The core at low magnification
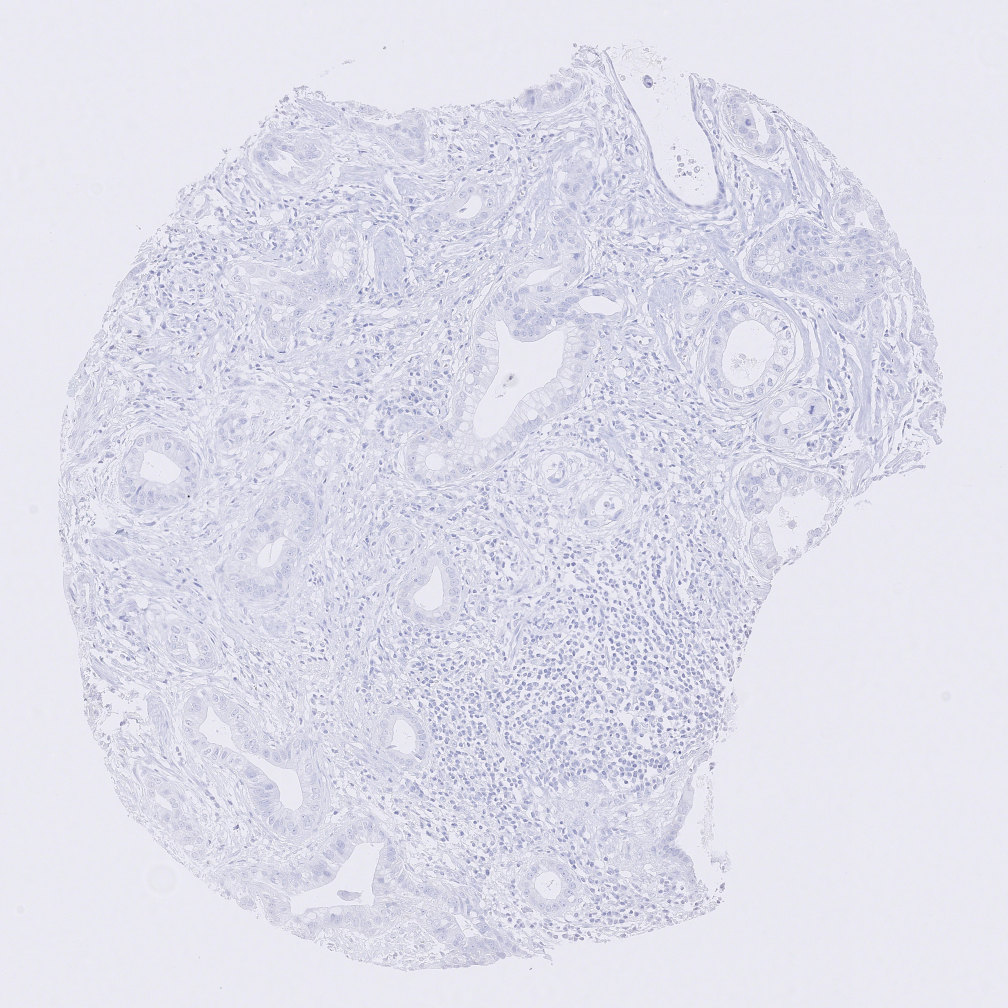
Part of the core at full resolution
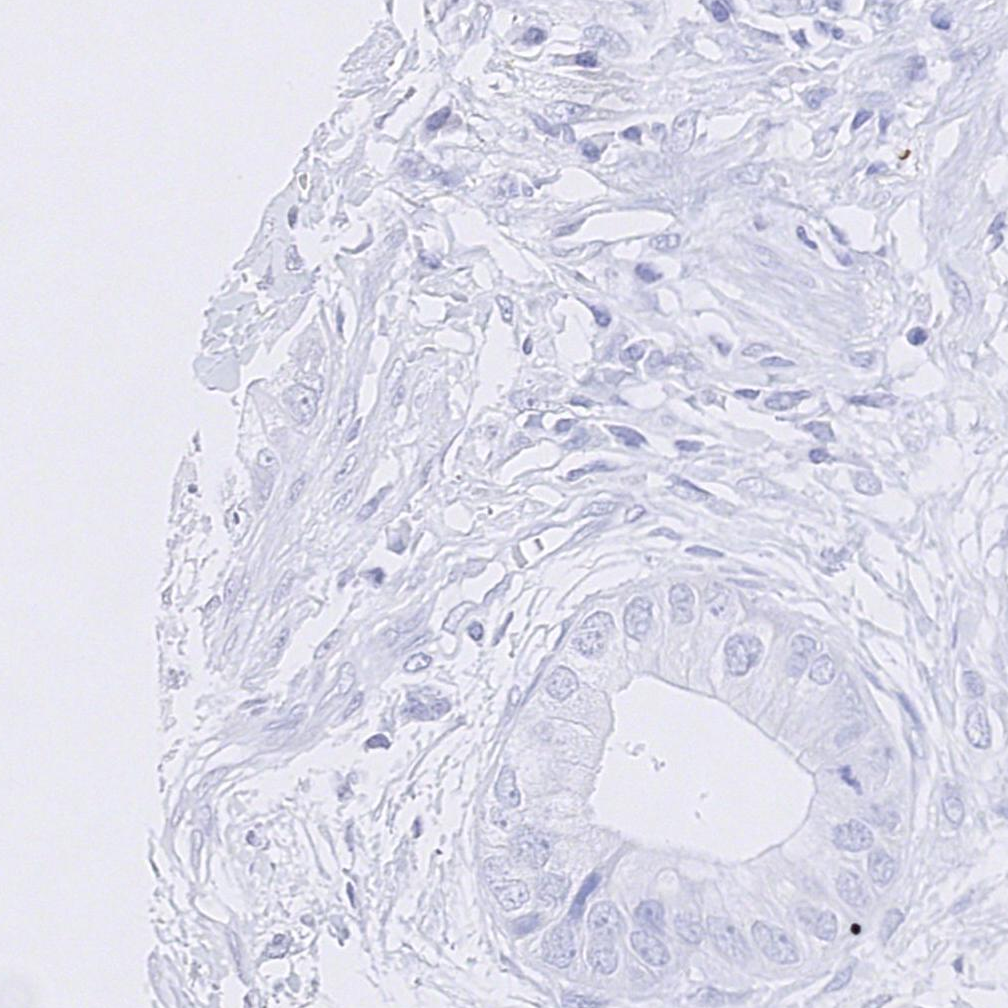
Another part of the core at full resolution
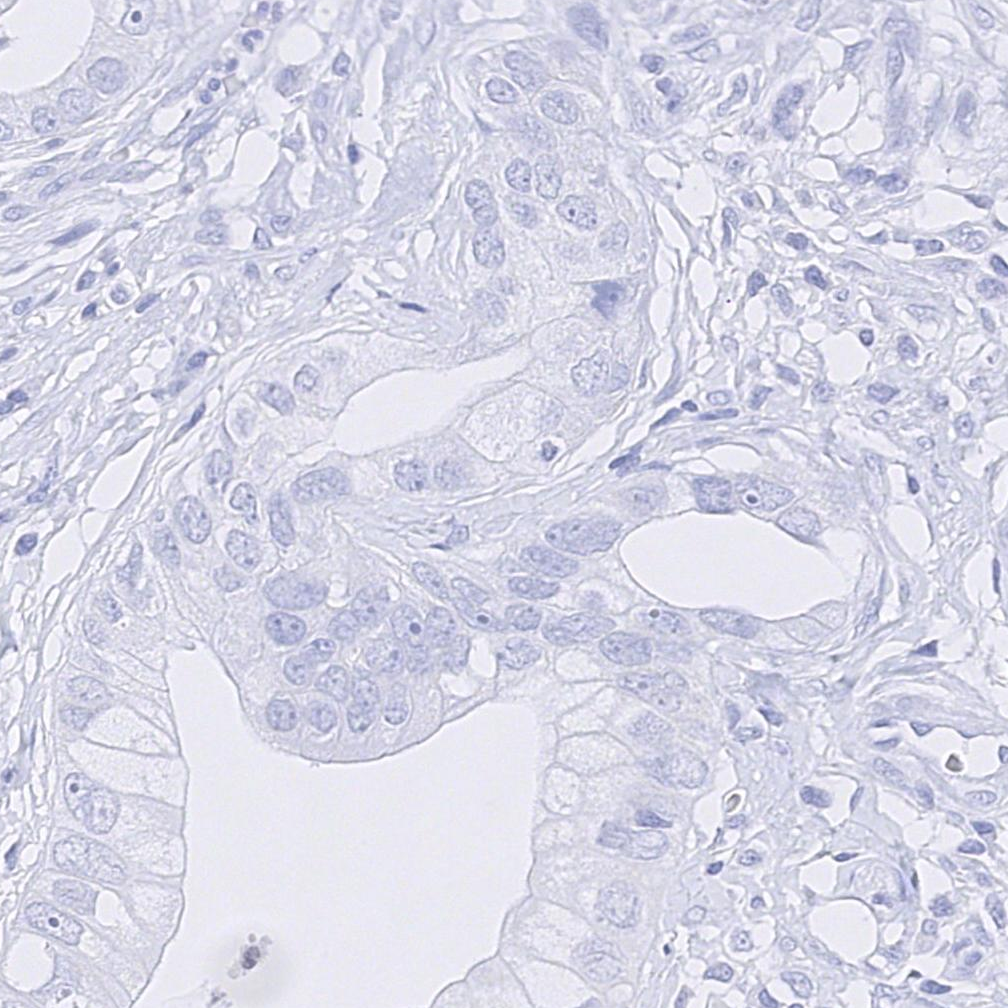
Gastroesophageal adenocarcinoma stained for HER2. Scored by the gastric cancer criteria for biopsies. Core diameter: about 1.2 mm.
{"her2_ihc_score": "0", "interpretation": "negative"}